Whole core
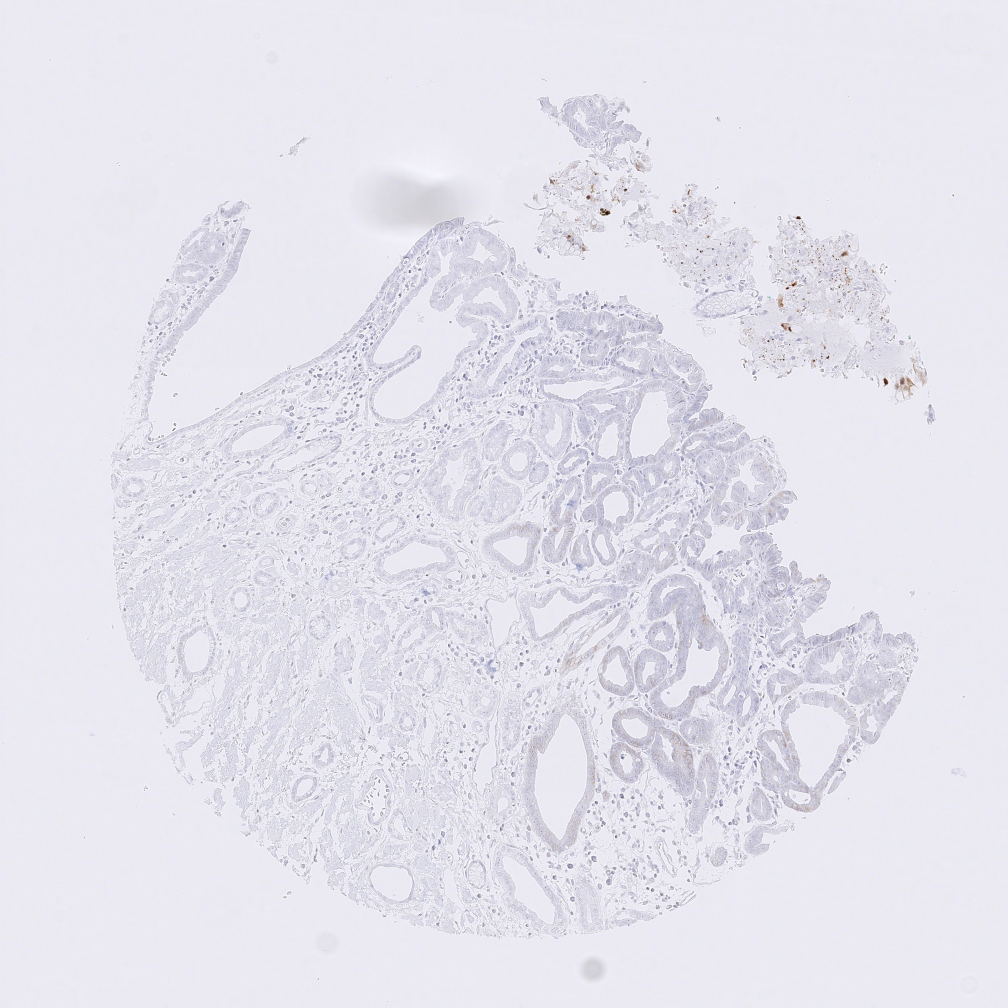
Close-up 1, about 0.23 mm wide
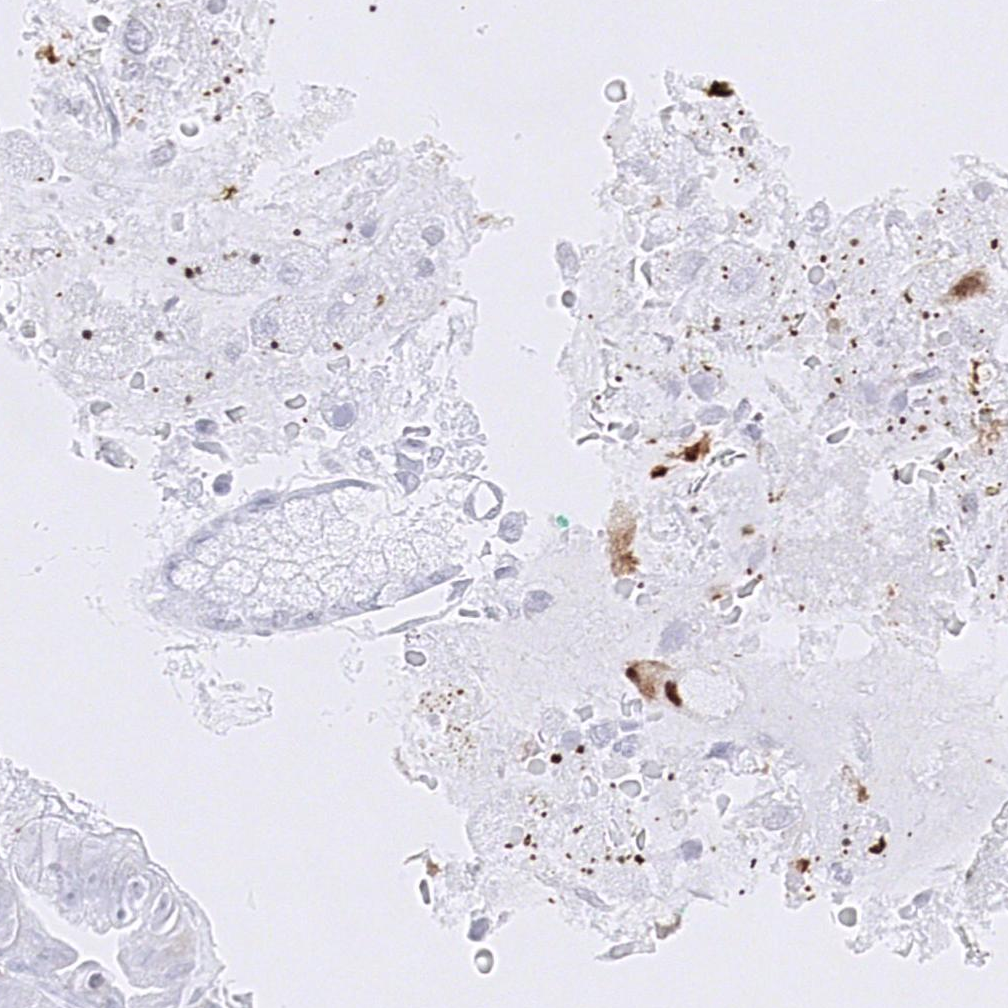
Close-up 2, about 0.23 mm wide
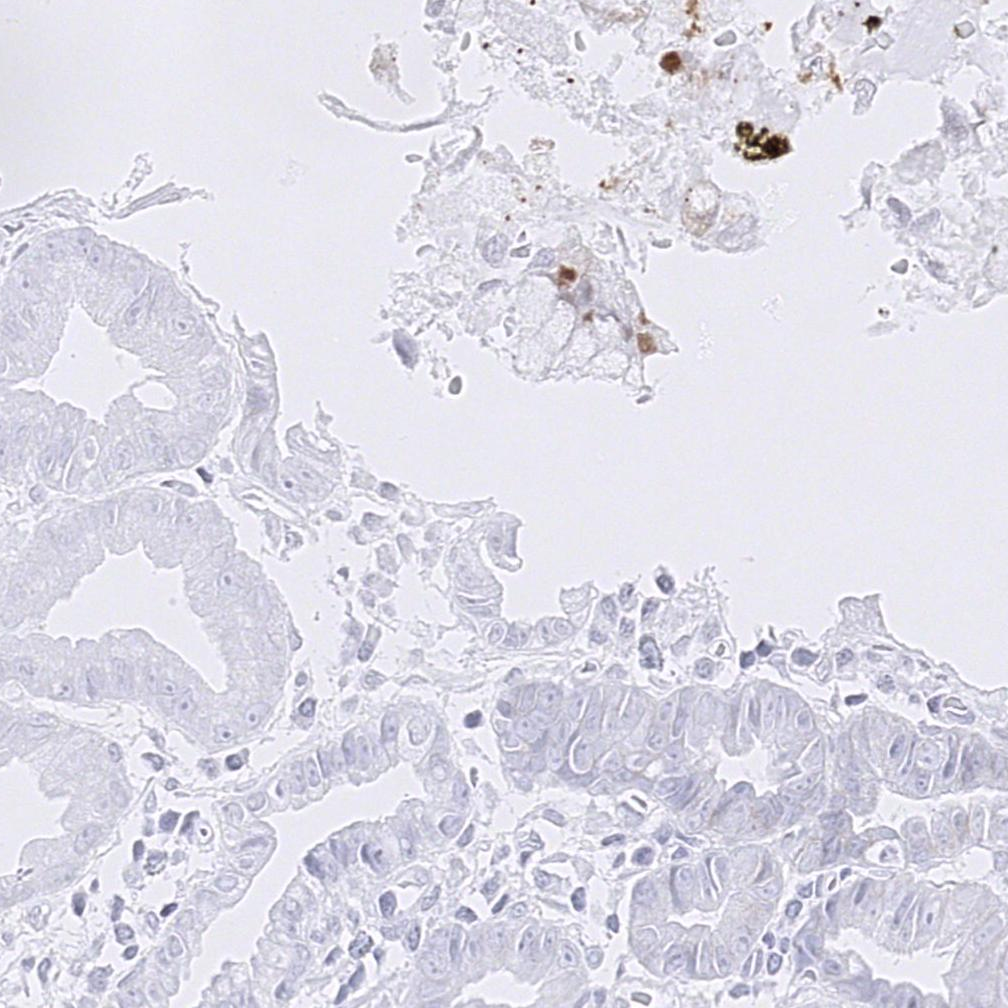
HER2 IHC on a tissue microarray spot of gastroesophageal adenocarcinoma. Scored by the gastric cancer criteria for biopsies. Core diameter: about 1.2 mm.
Score 0, which is negative.